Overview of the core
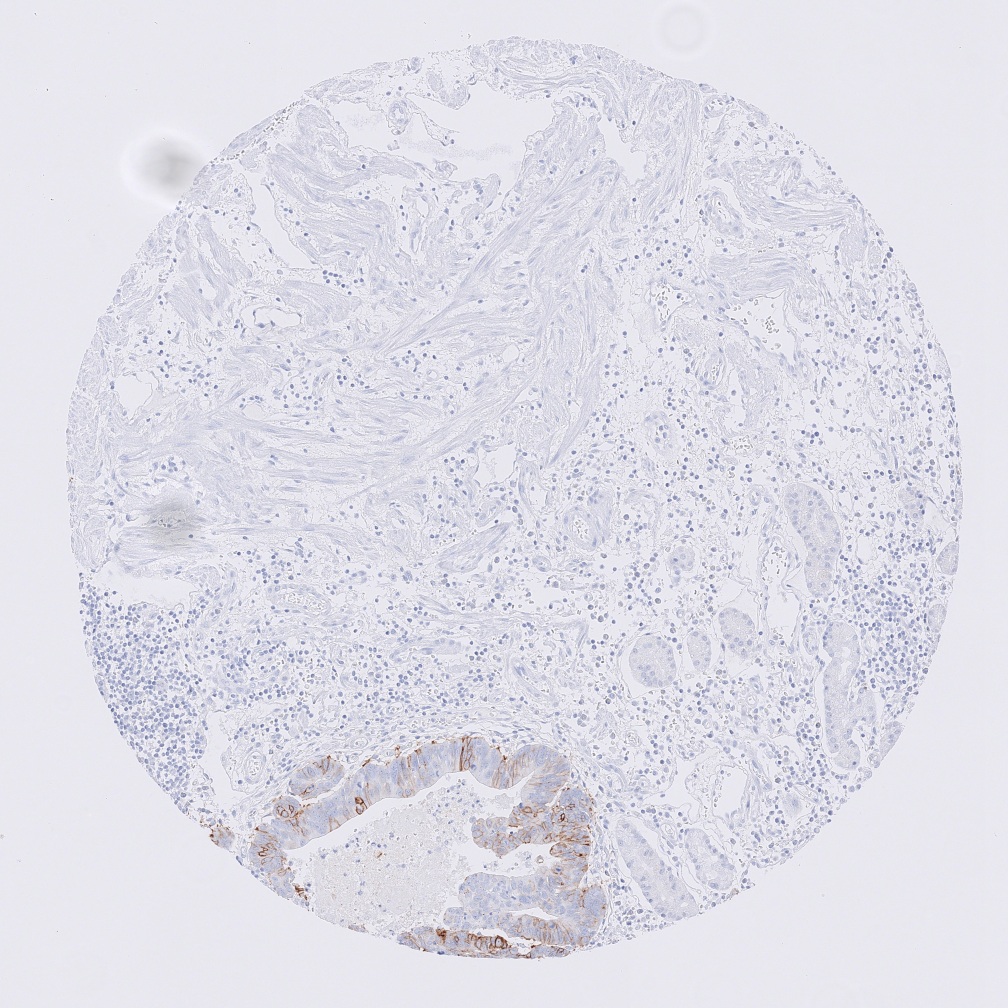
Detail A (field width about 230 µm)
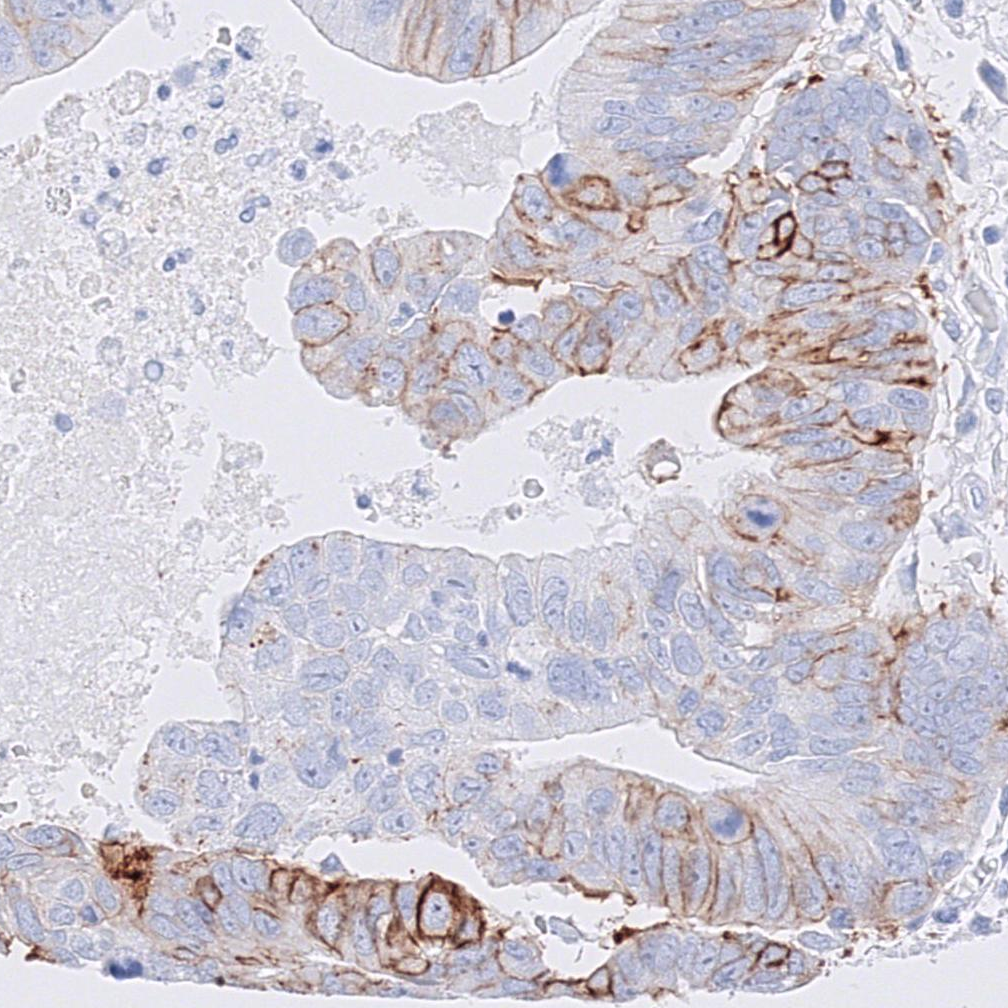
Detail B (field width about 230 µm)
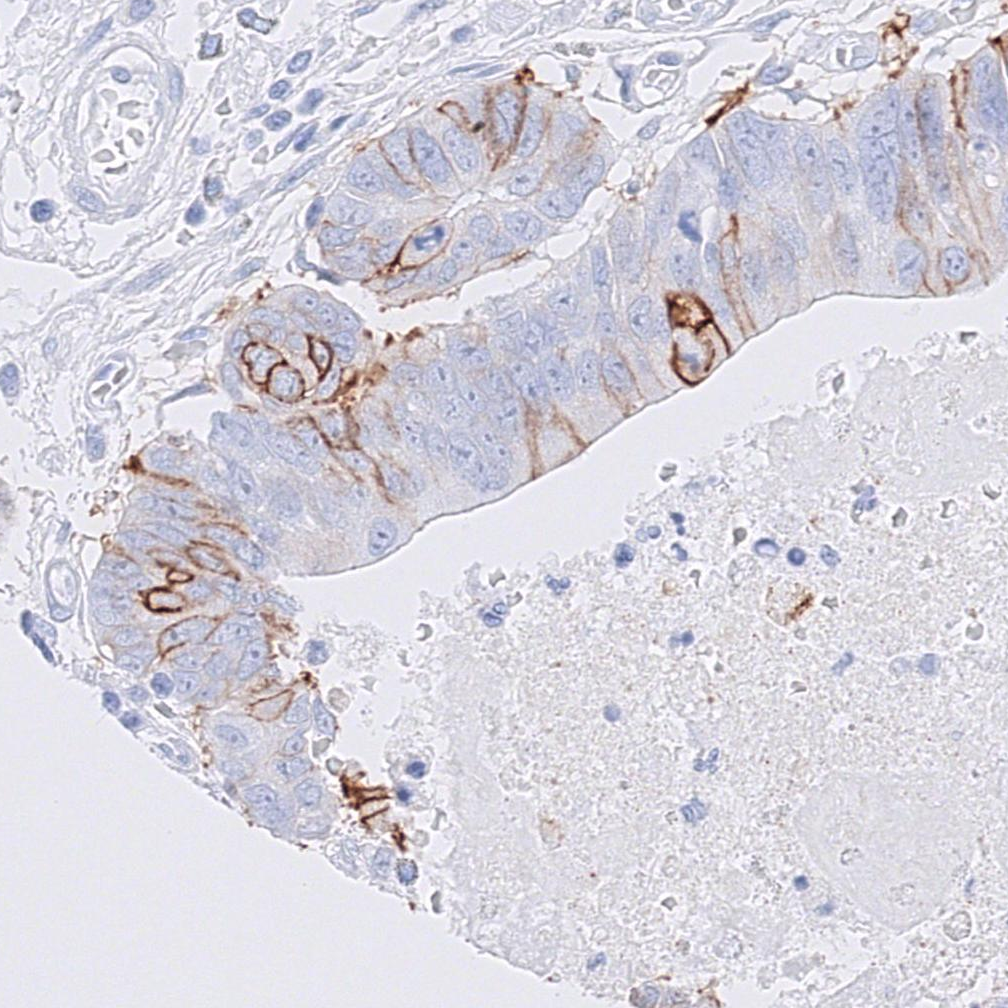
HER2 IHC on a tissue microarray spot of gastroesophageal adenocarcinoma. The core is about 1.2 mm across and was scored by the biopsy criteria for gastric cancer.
IHC score: 3+, positive. This score means strong complete, basolateral or lateral membrane staining in a group of at least 5 tumor cells.